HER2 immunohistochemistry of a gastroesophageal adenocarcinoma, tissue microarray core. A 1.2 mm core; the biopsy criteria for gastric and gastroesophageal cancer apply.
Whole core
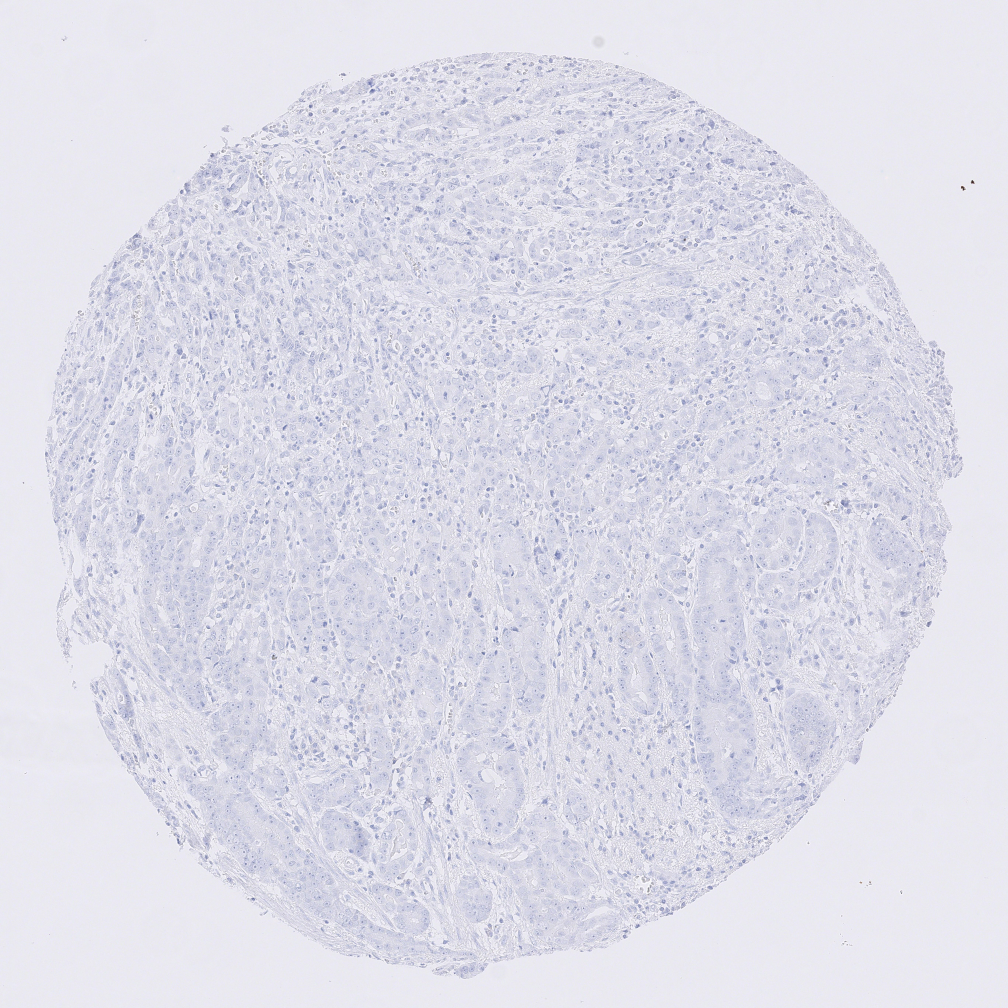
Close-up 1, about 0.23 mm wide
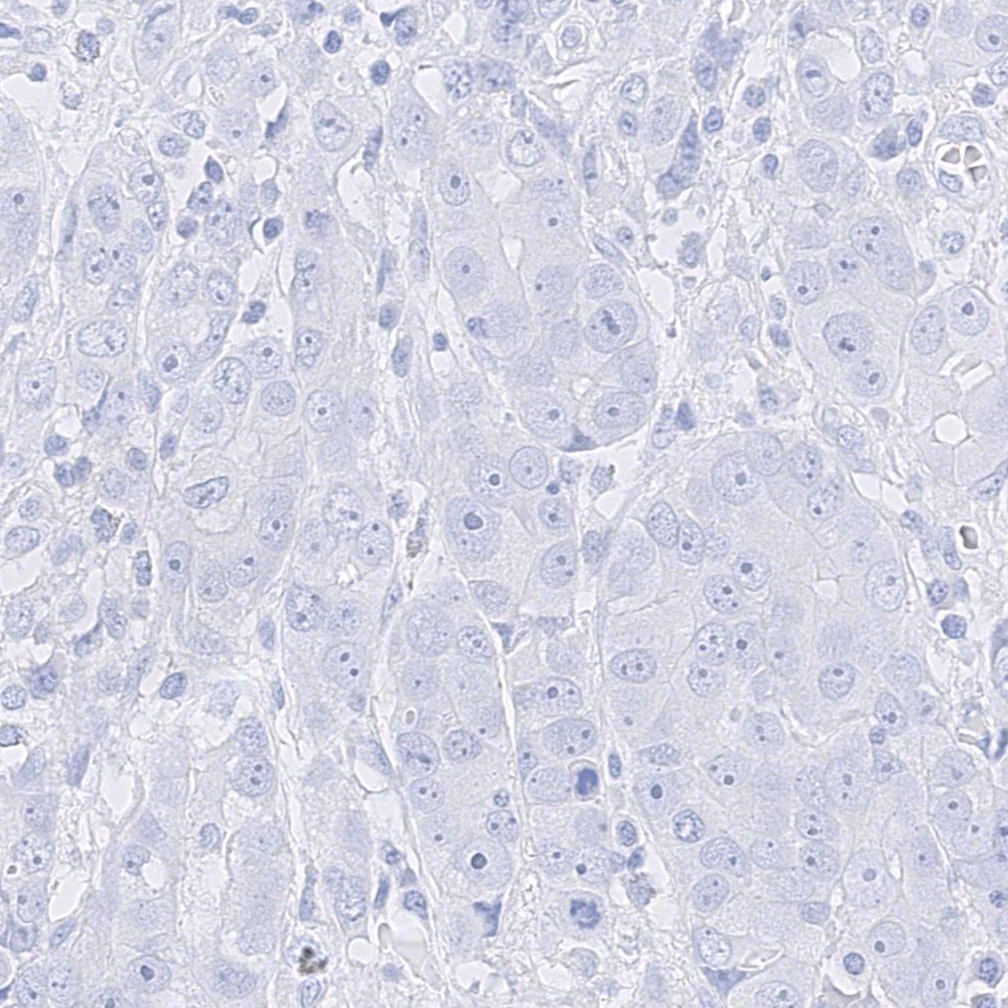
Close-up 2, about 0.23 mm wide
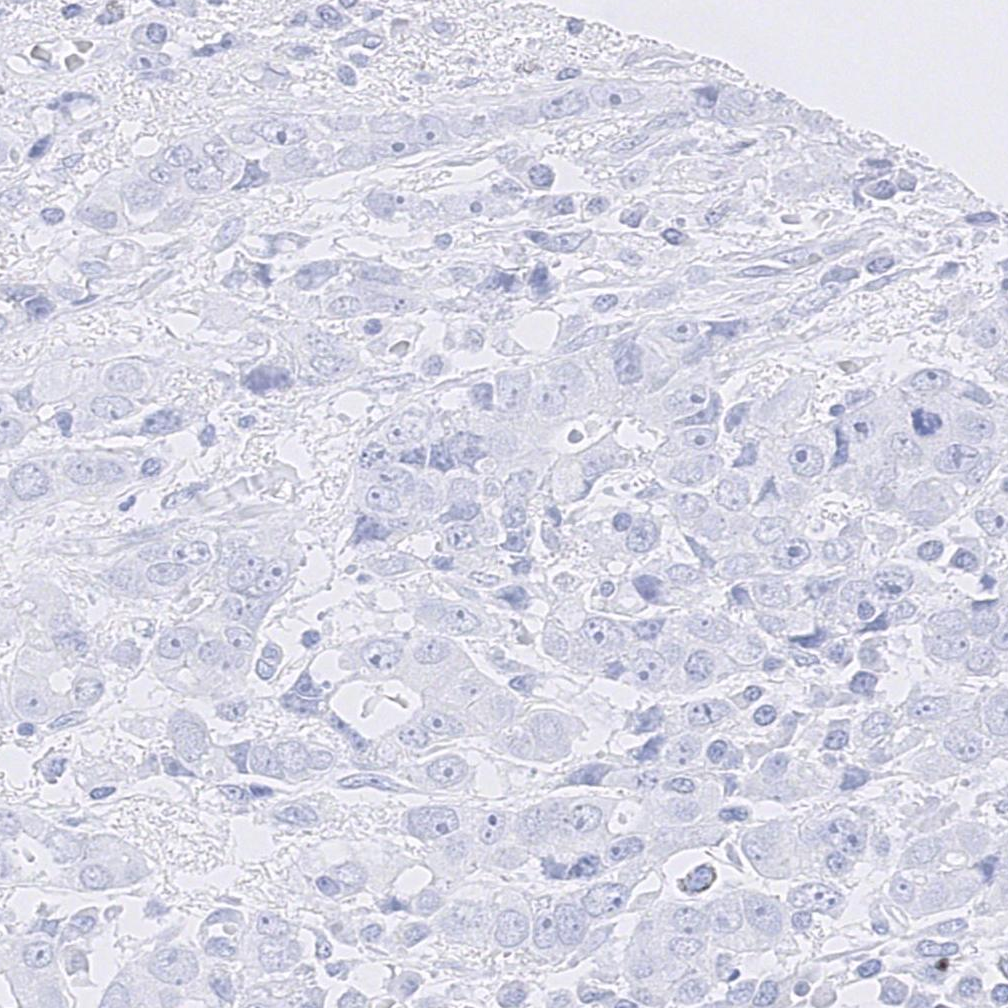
IHC score: 0
Interpretation: negative